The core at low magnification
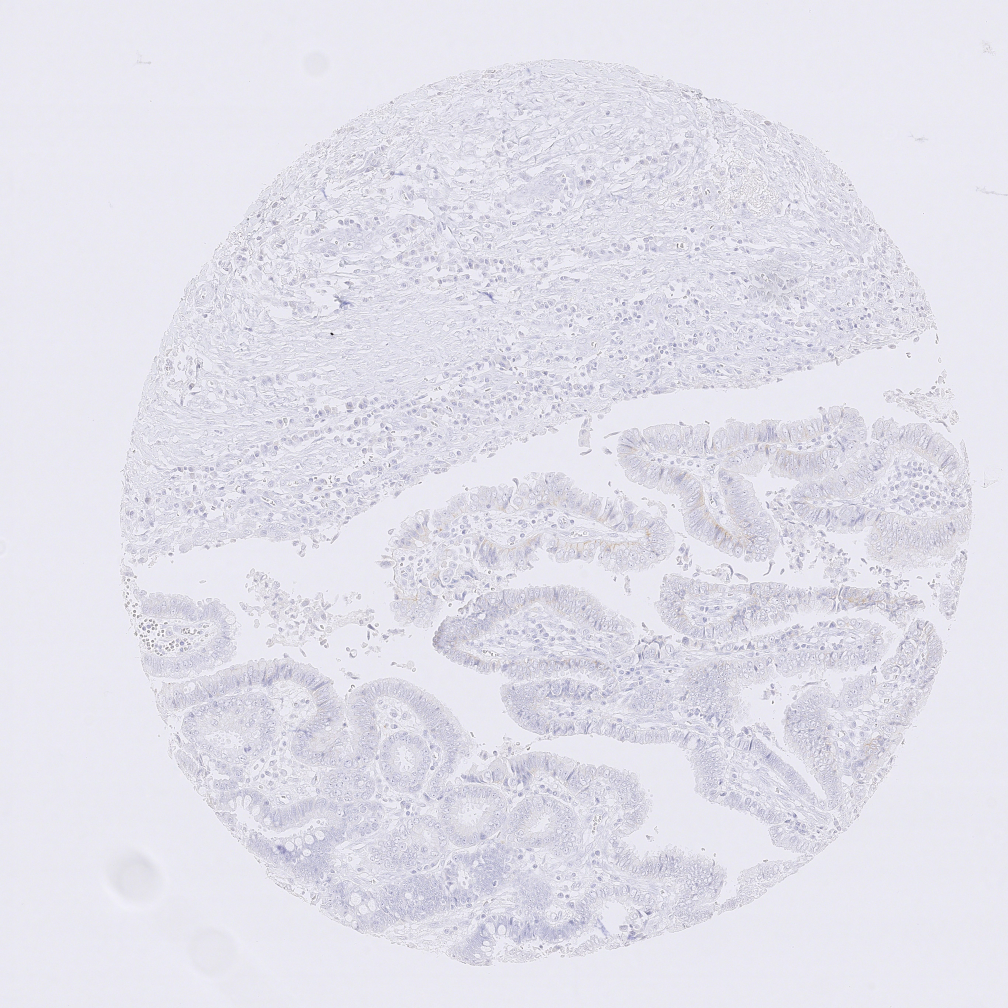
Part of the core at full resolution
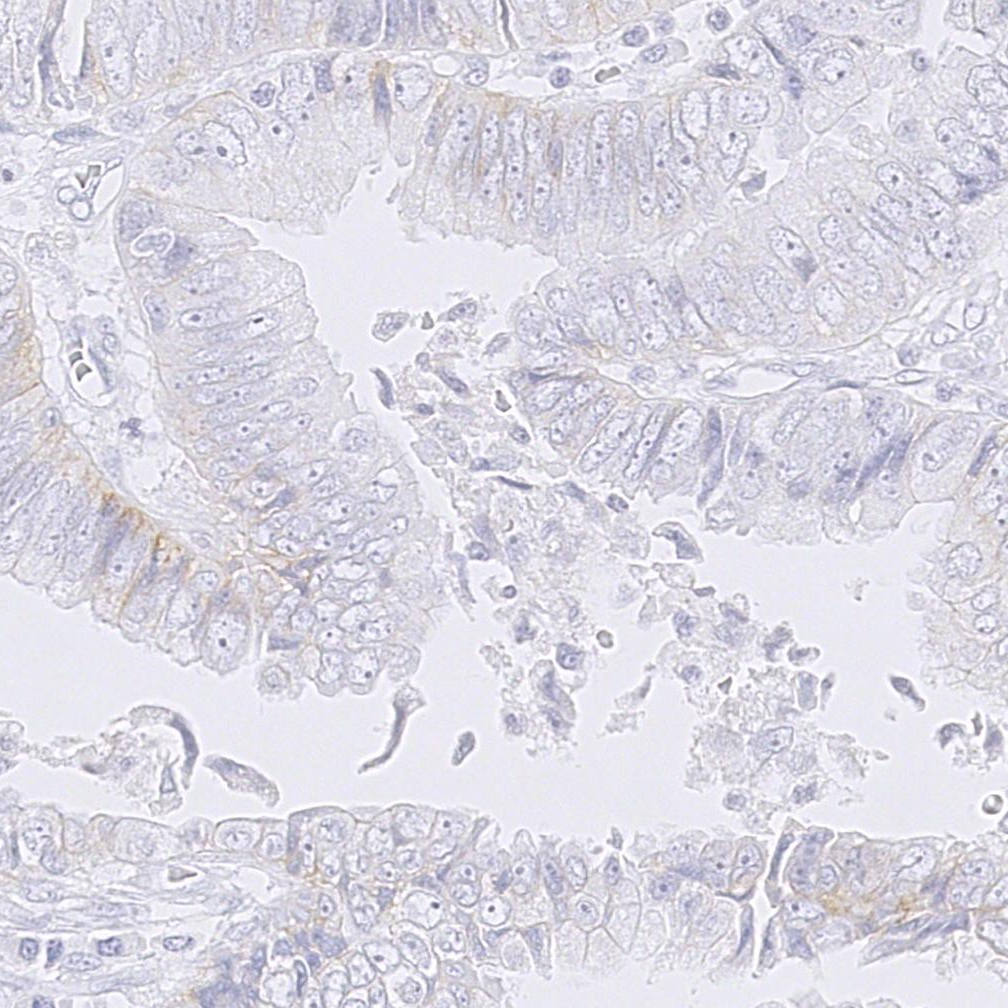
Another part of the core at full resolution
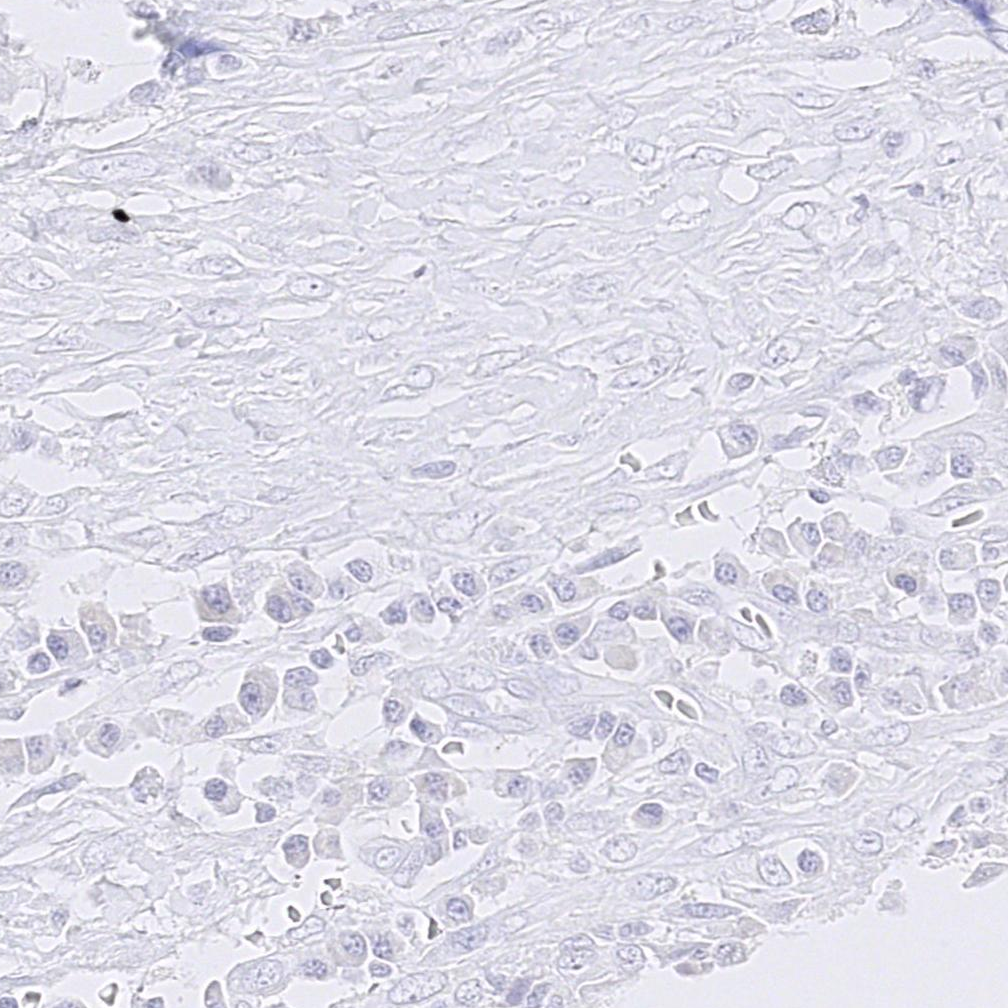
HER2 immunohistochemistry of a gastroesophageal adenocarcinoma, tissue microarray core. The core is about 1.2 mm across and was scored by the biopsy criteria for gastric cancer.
Score 0, which is negative.